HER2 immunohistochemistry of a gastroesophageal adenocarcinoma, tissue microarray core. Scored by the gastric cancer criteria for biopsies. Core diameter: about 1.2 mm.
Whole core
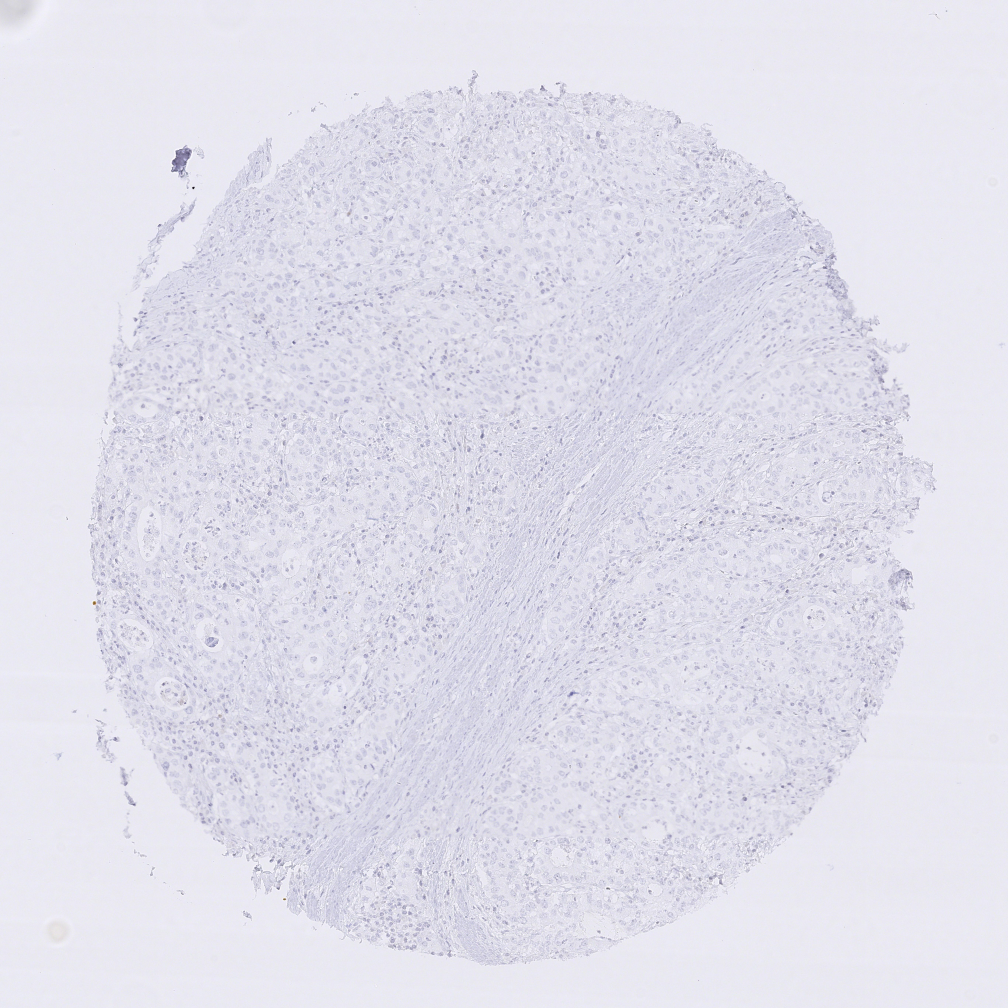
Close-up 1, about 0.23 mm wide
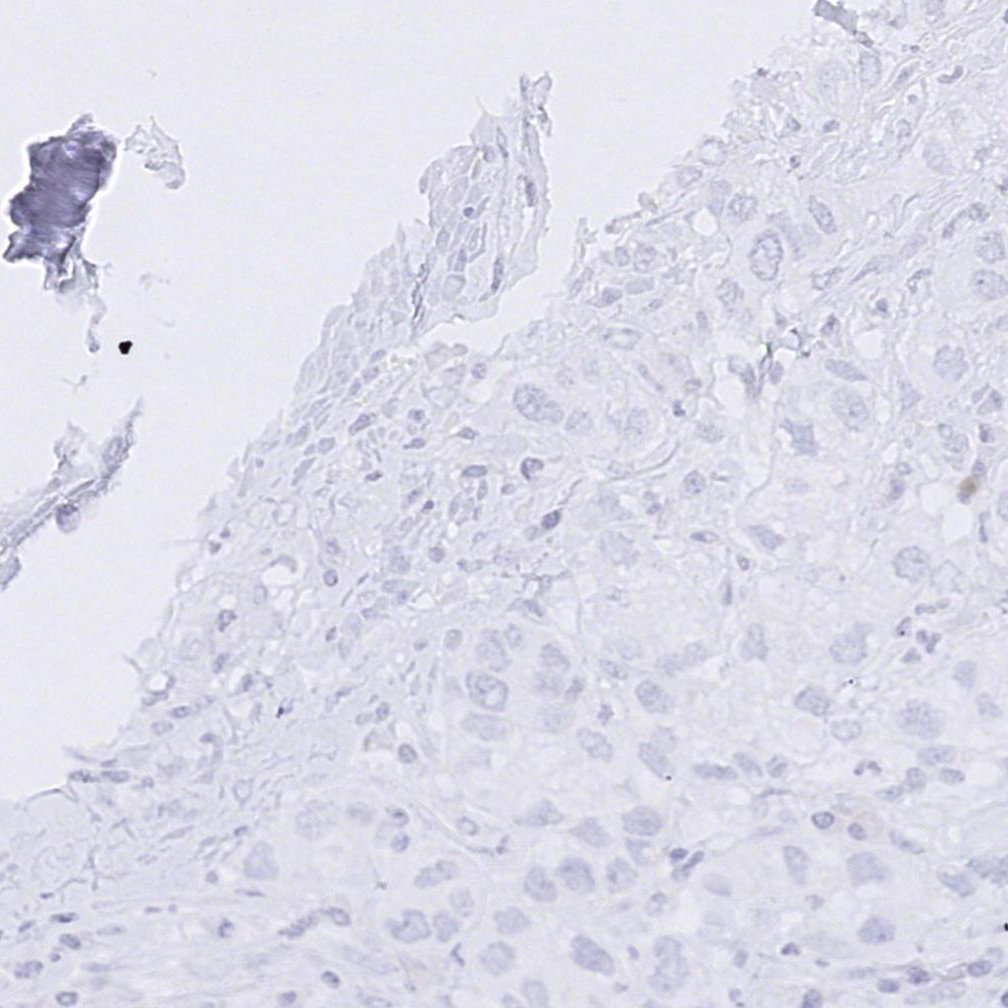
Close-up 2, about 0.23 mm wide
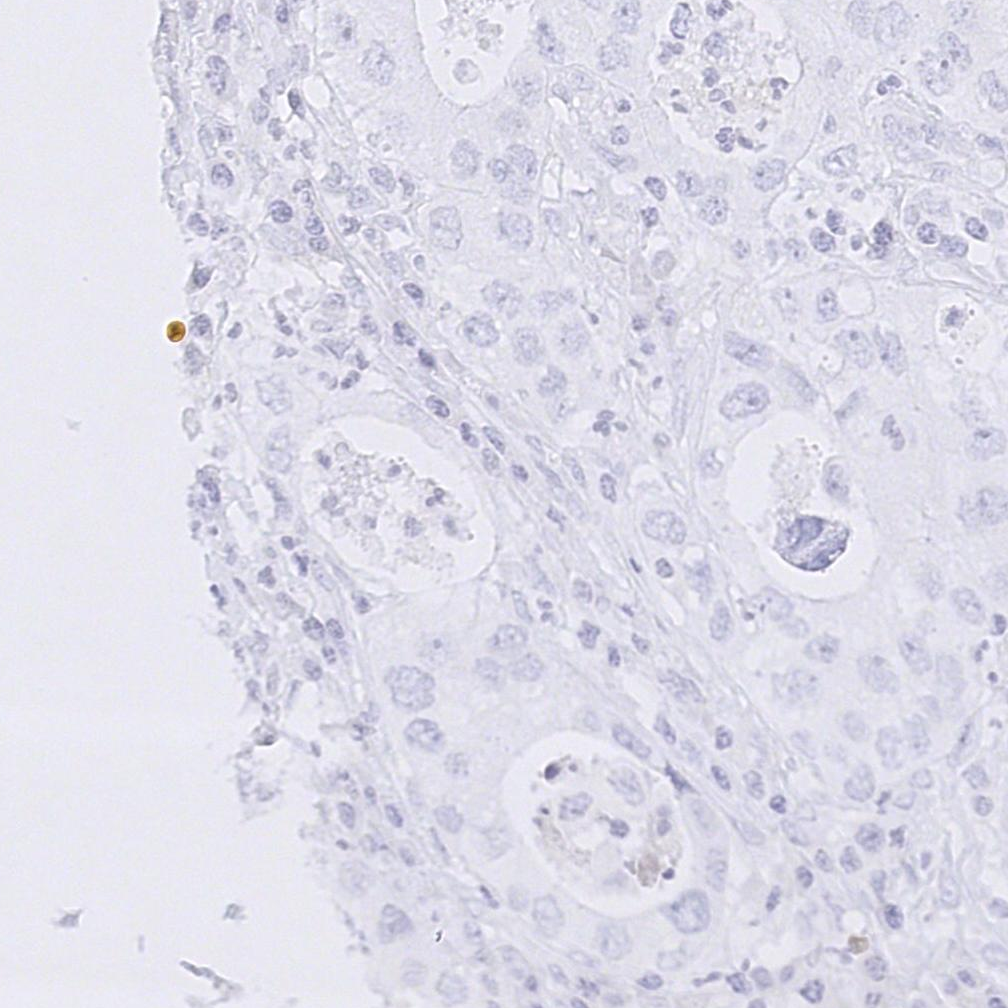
HER2 IHC score: 0
Interpretation: negative